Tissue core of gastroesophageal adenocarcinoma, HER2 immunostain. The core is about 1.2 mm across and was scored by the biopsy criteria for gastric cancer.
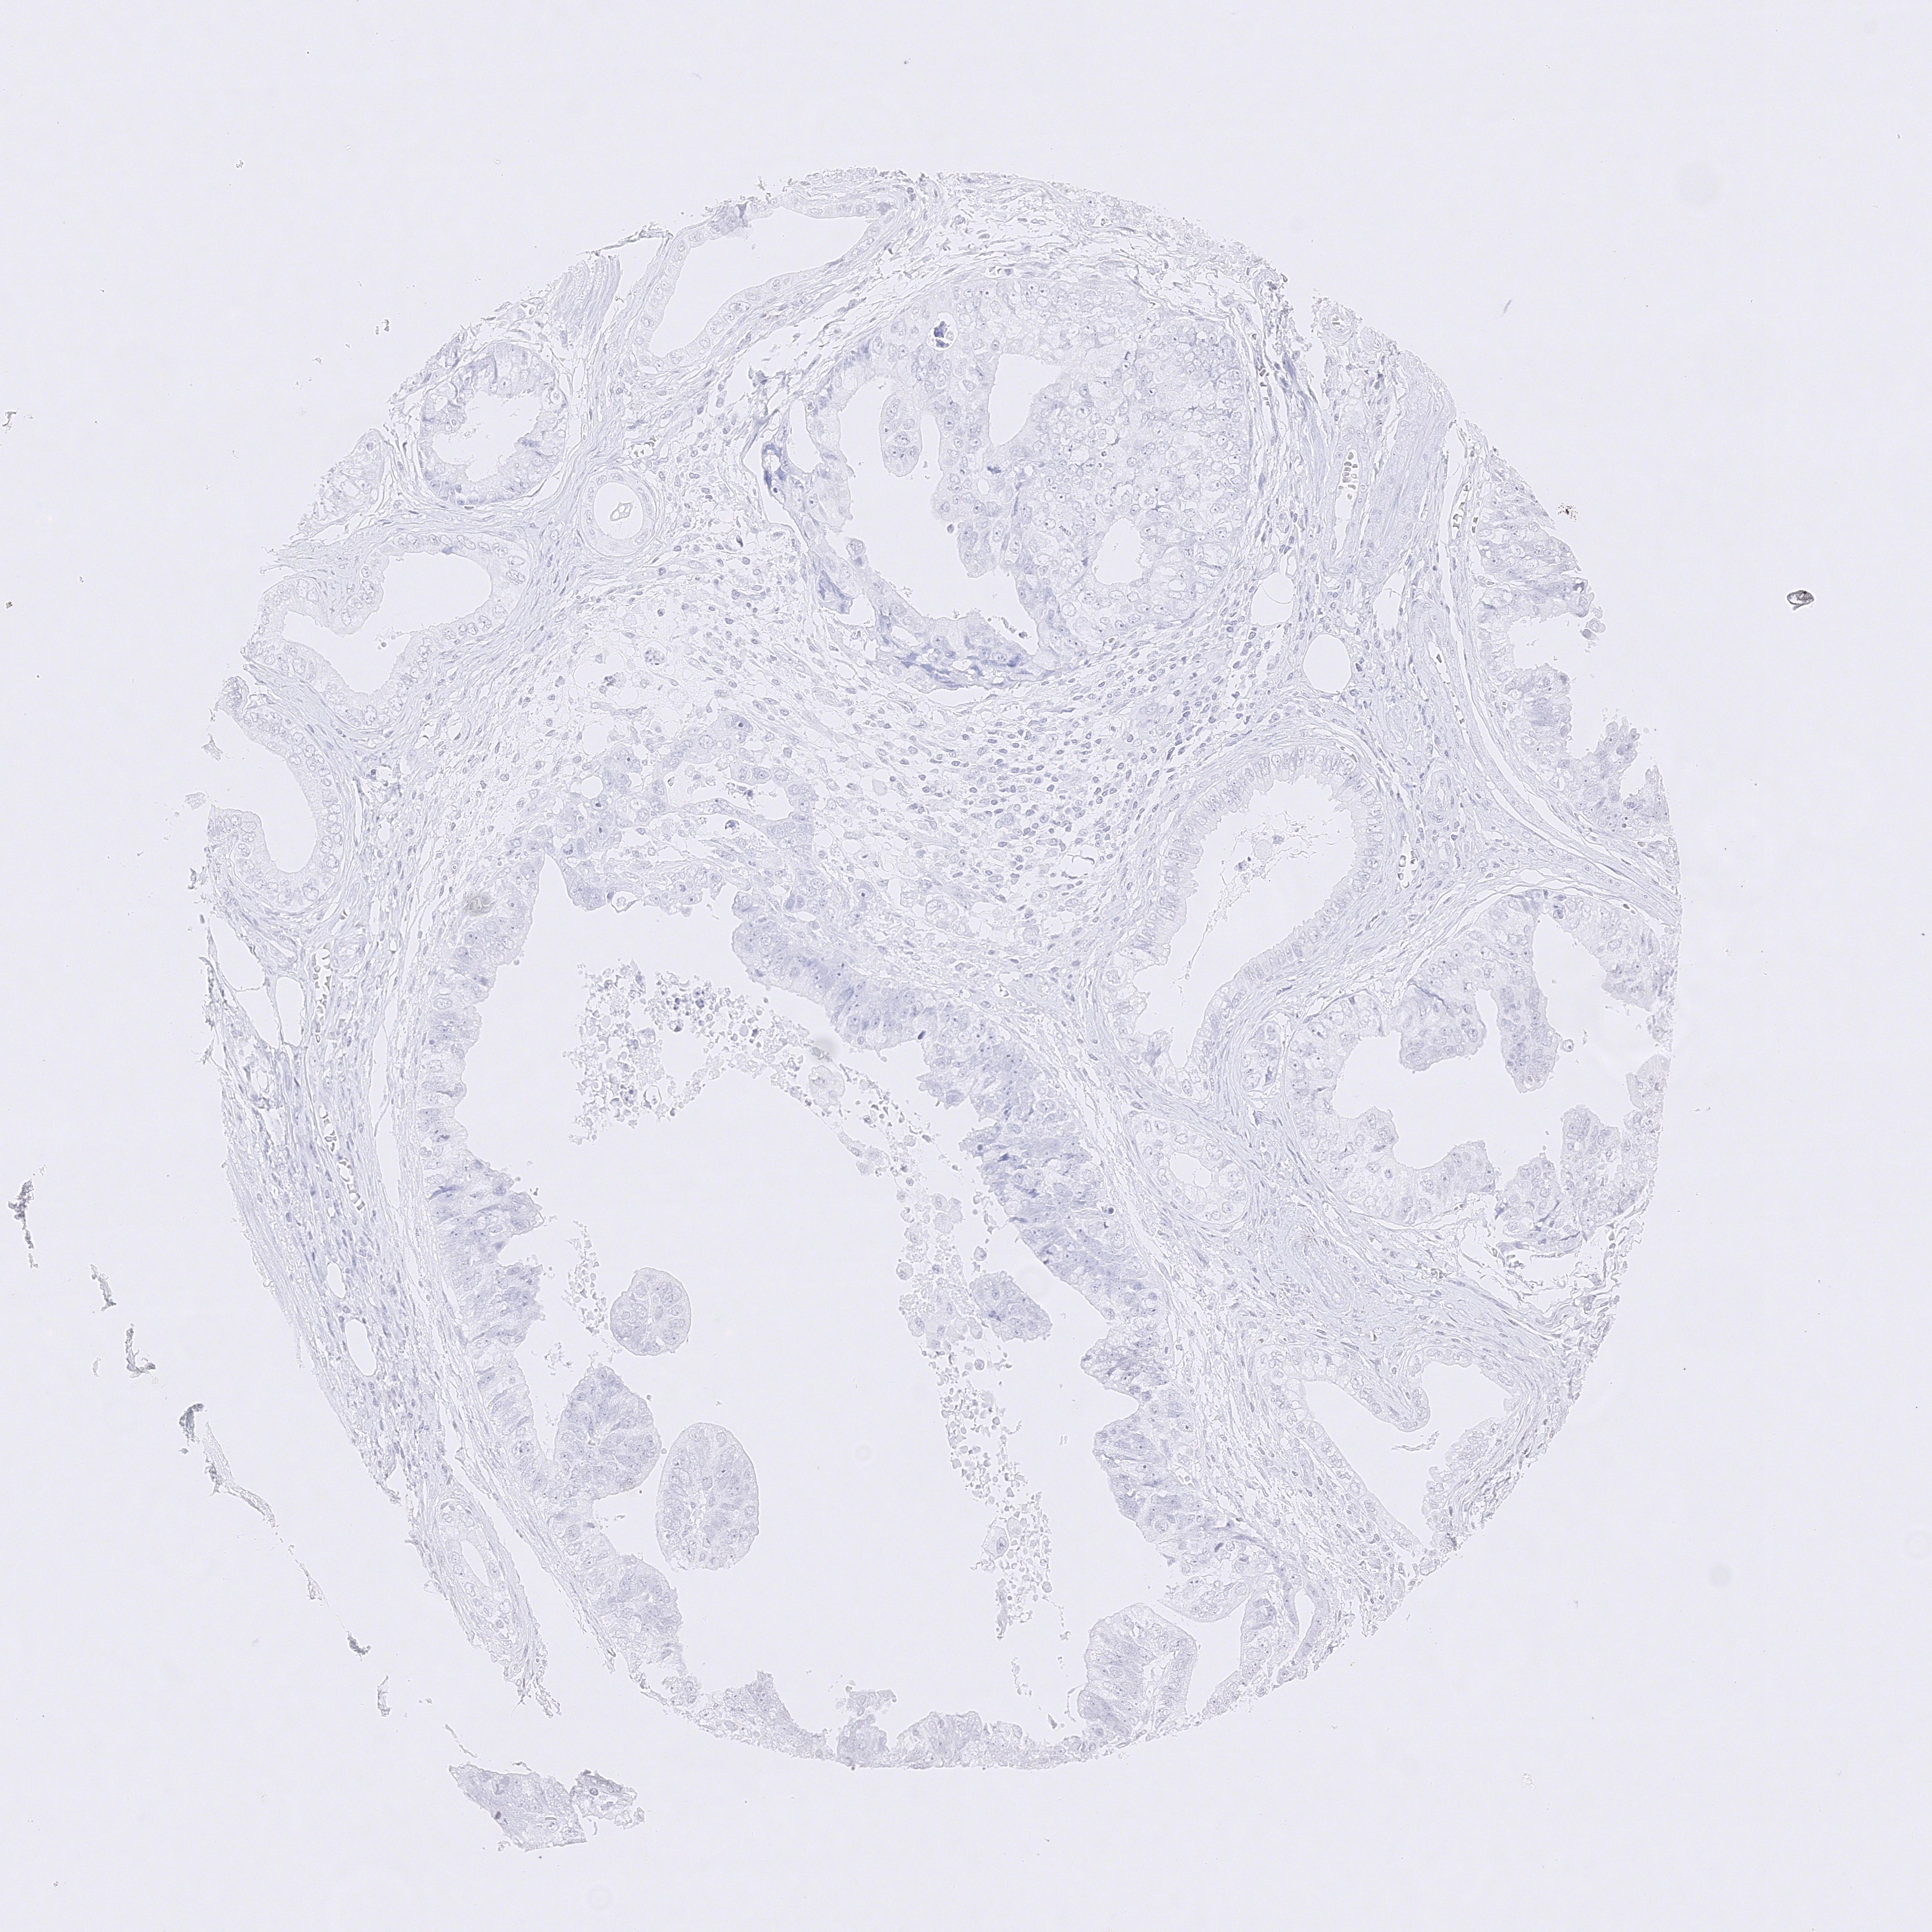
IHC score: 0
Interpretation: negative